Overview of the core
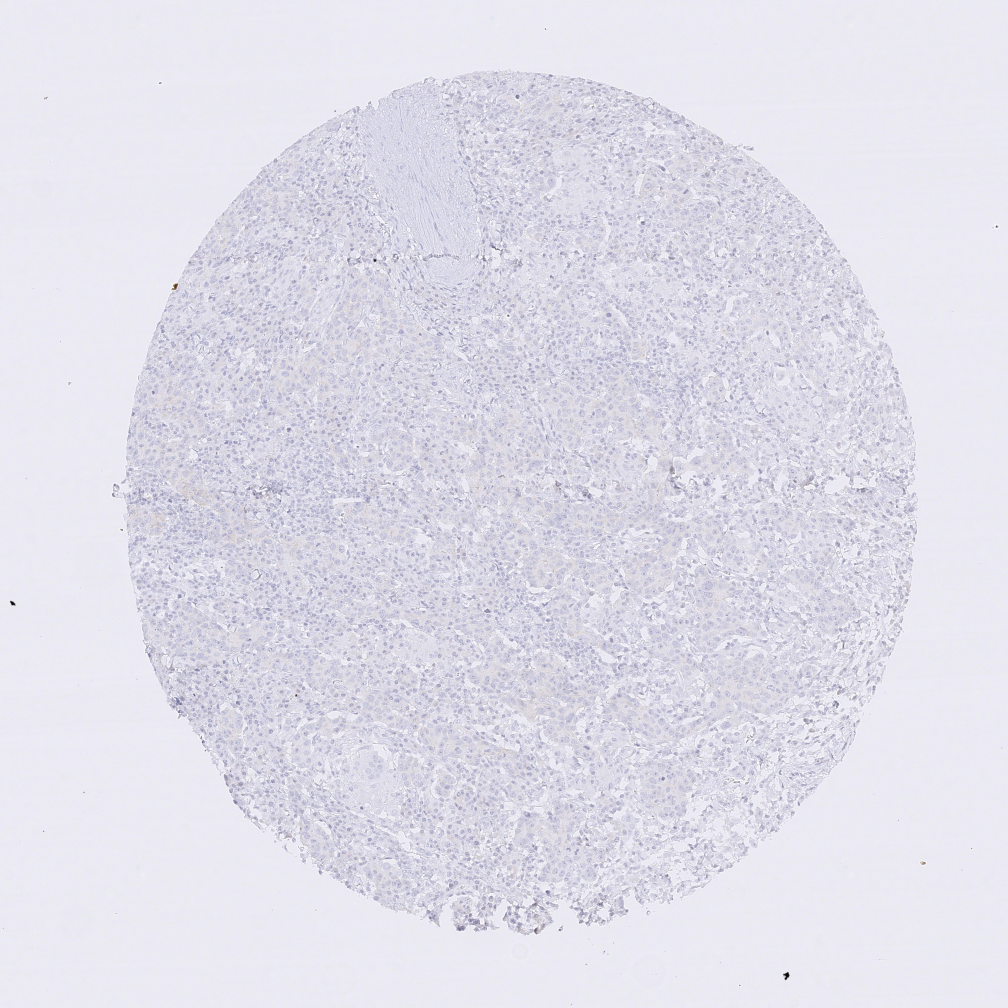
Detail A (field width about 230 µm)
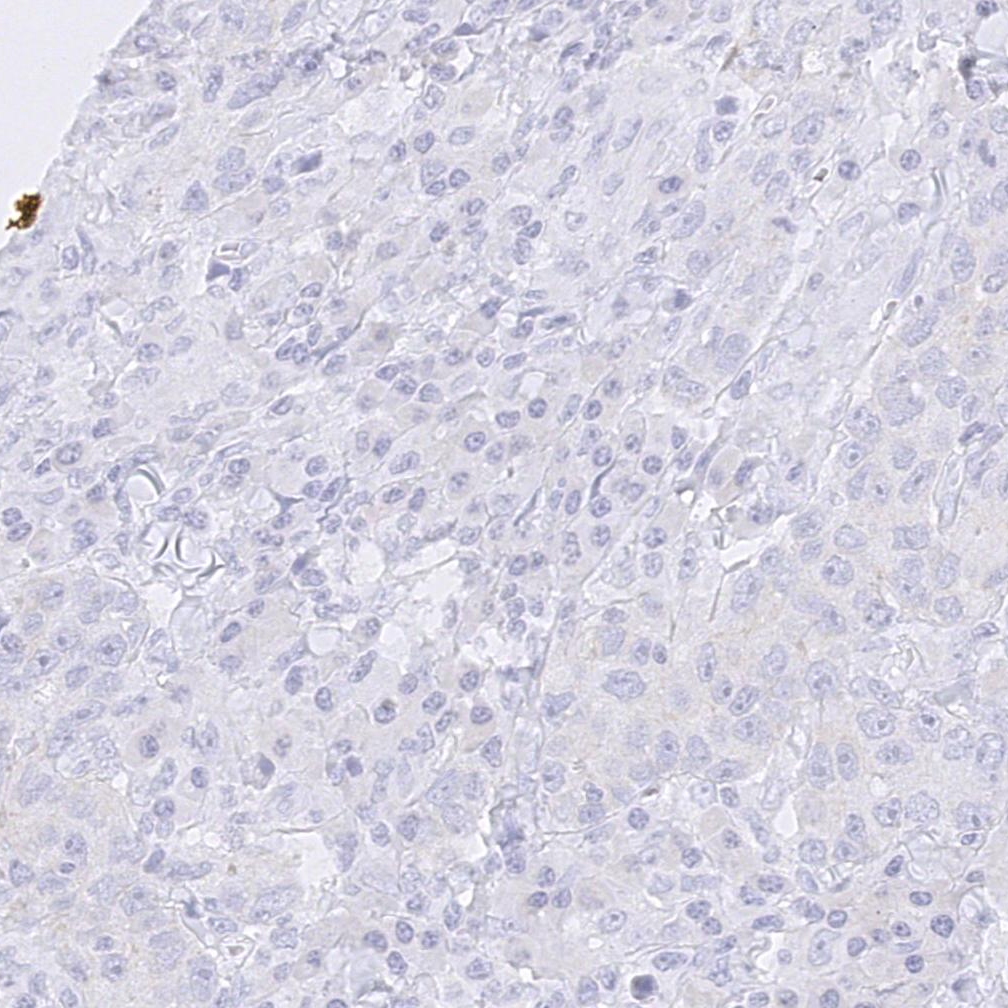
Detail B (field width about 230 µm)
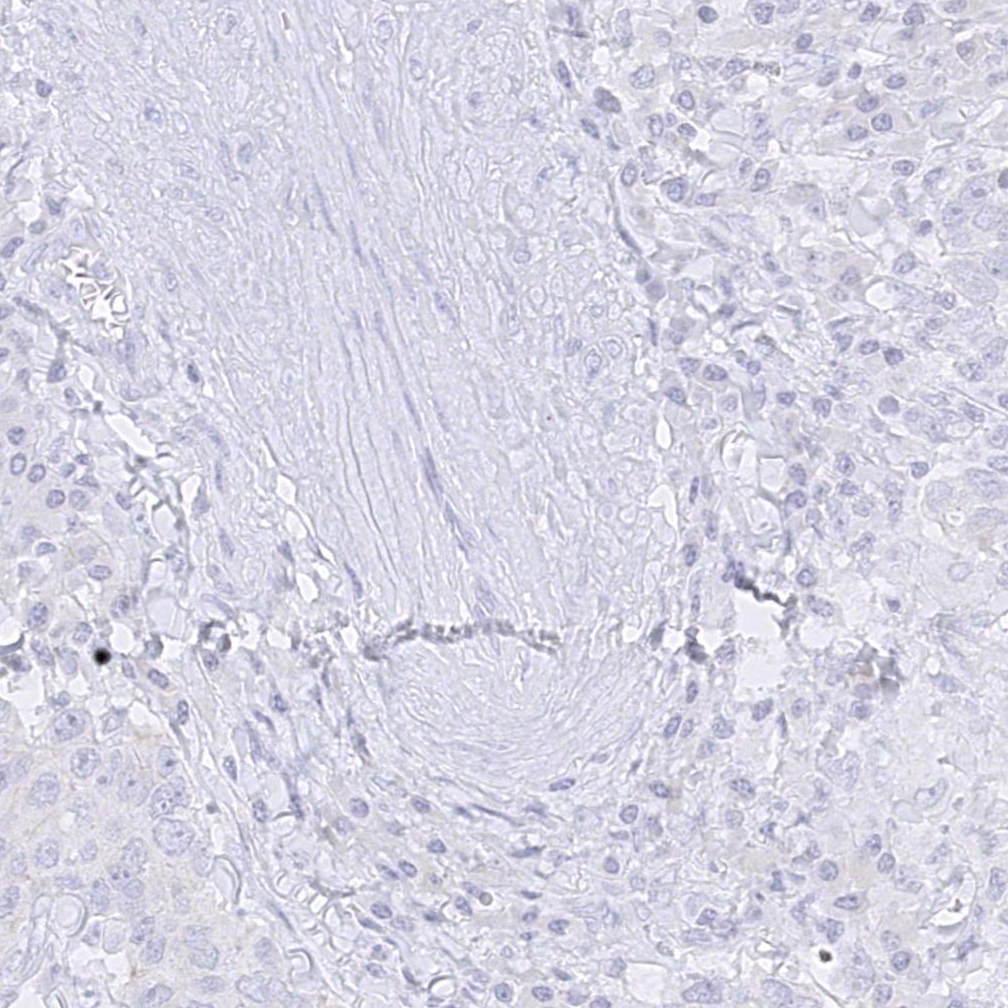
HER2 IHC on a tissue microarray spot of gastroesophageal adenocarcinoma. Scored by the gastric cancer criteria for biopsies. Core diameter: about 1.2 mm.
HER2 score: 0
Interpretation: negative